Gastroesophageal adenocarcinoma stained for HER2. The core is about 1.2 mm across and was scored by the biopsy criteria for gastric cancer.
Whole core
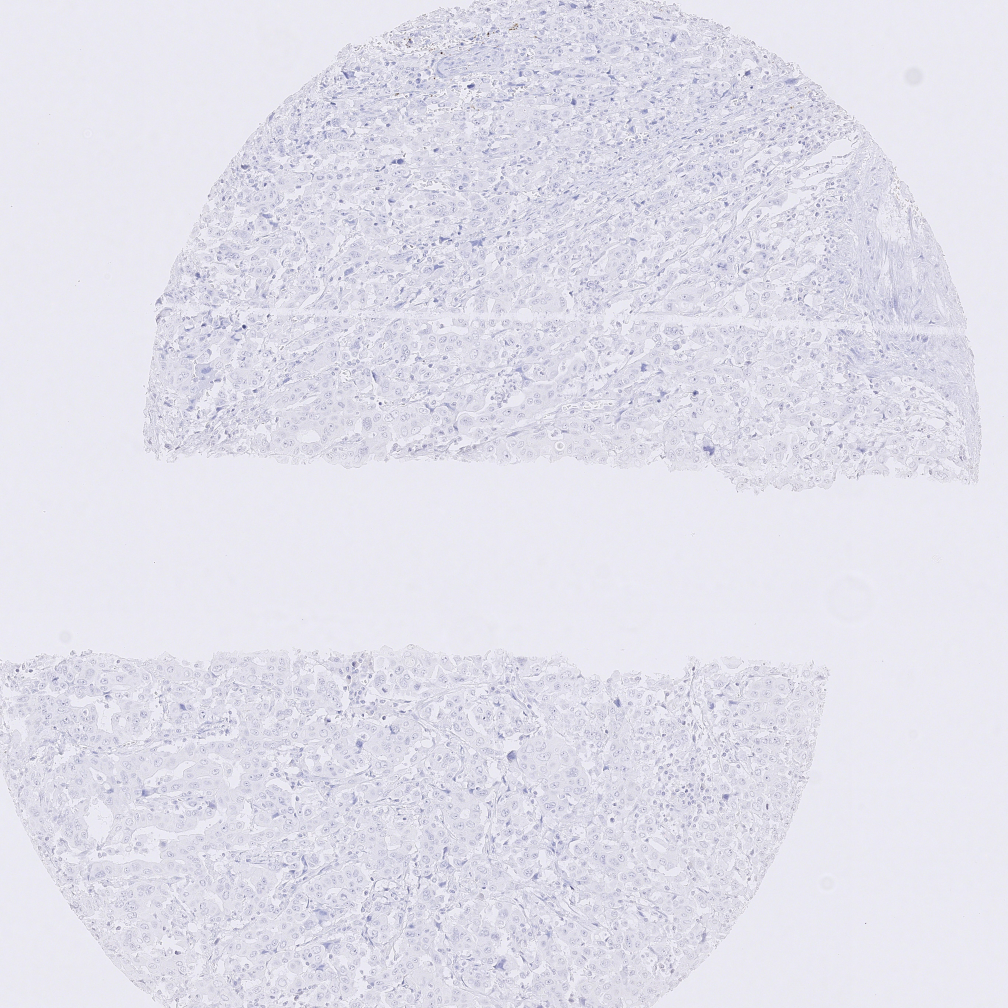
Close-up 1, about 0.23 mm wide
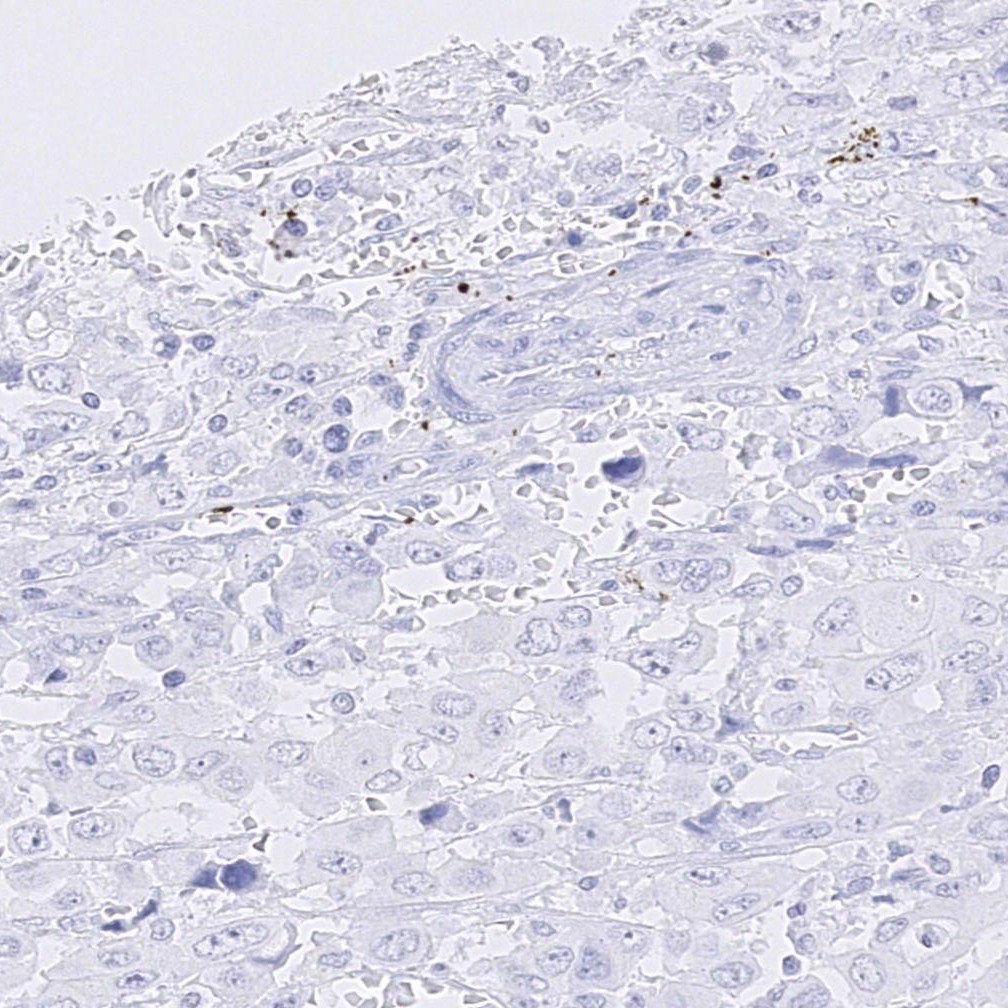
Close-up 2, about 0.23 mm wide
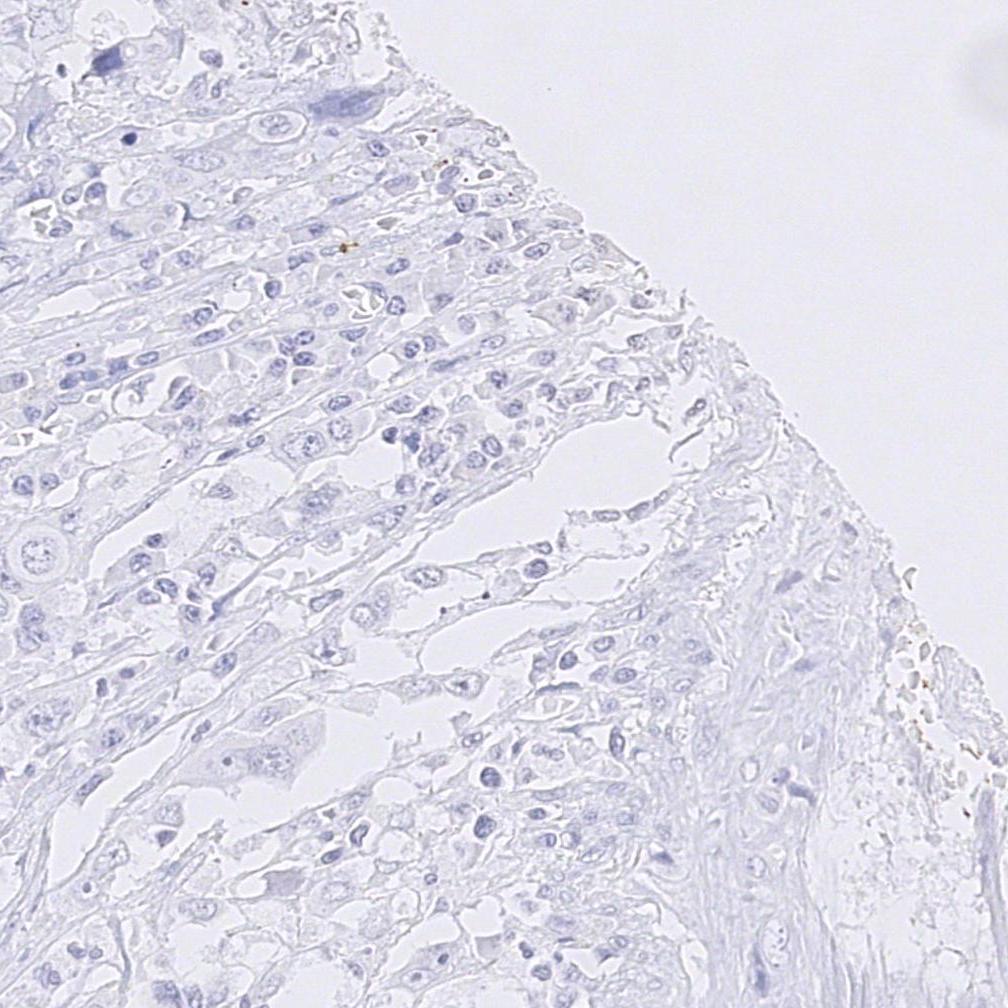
{"her2_ihc_score": "0", "interpretation": "negative"}